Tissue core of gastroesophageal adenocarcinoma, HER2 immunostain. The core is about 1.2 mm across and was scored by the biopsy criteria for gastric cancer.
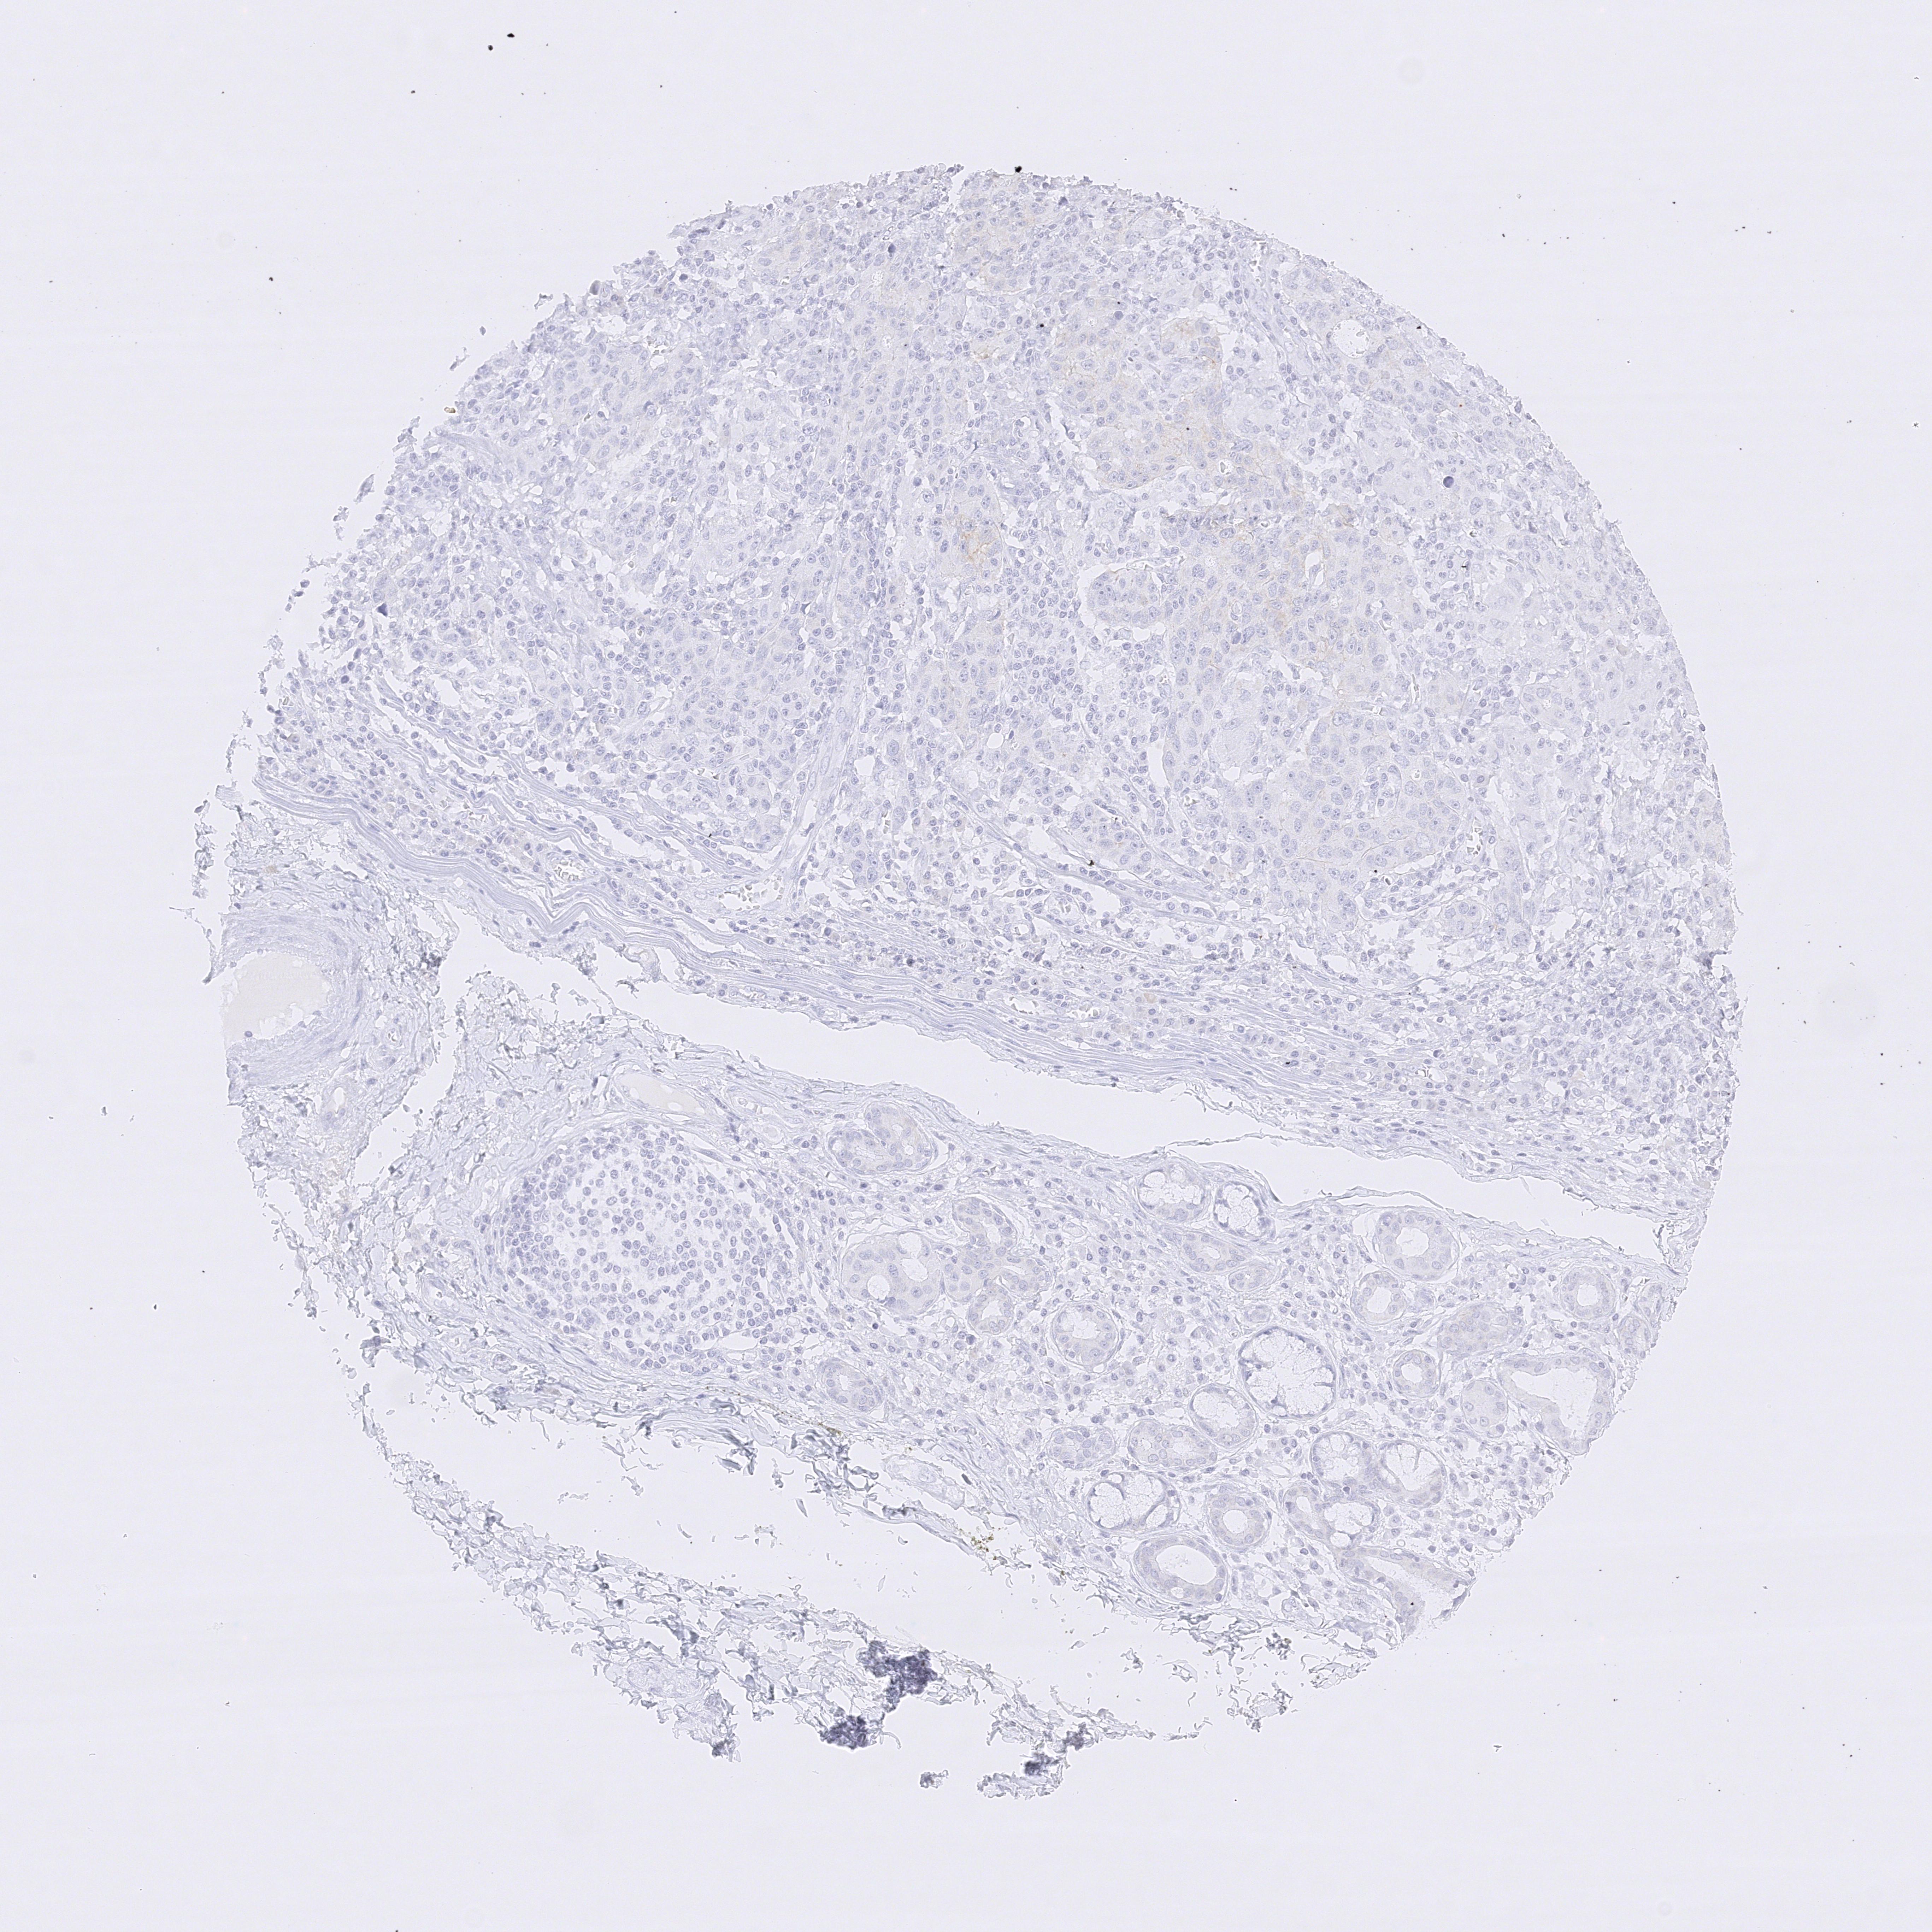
{"her2_score": "0", "interpretation": "negative"}